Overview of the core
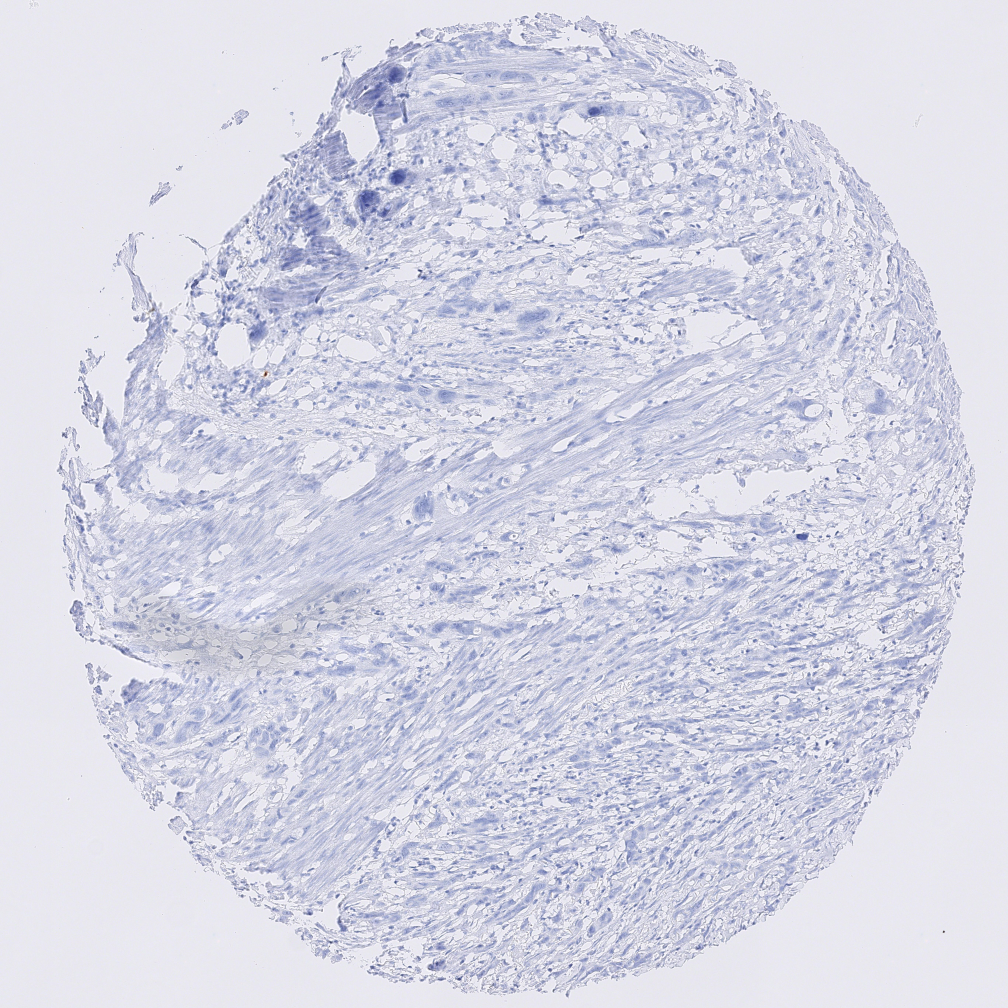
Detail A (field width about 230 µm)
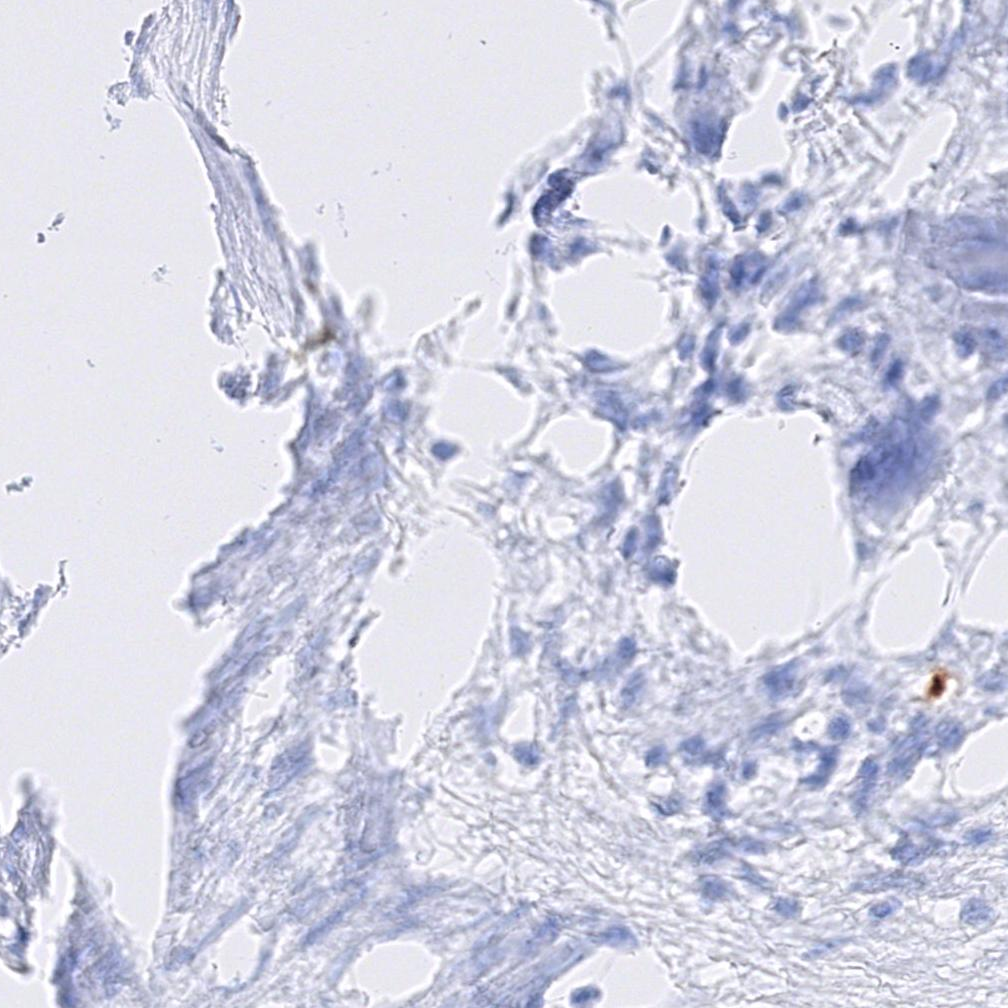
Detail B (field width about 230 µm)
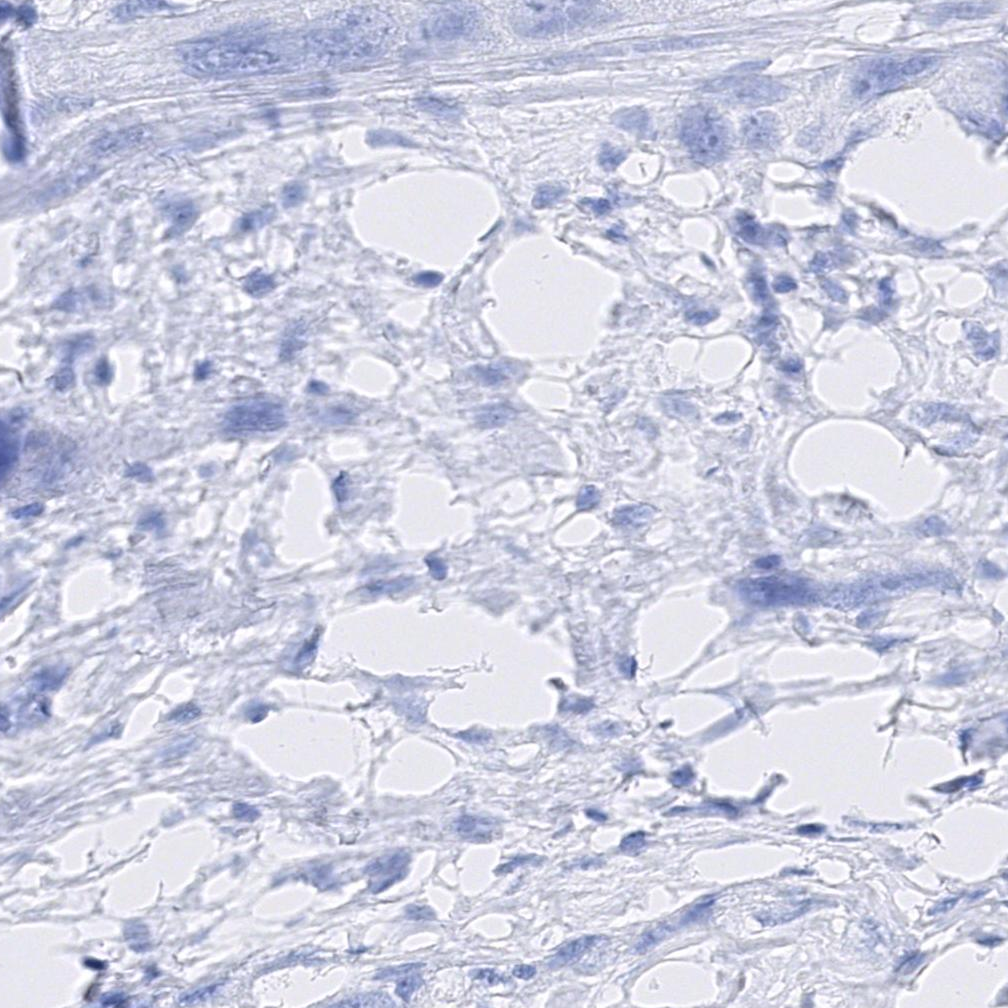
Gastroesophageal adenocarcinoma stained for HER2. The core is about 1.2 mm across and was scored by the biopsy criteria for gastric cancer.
IHC score: 0 (negative).